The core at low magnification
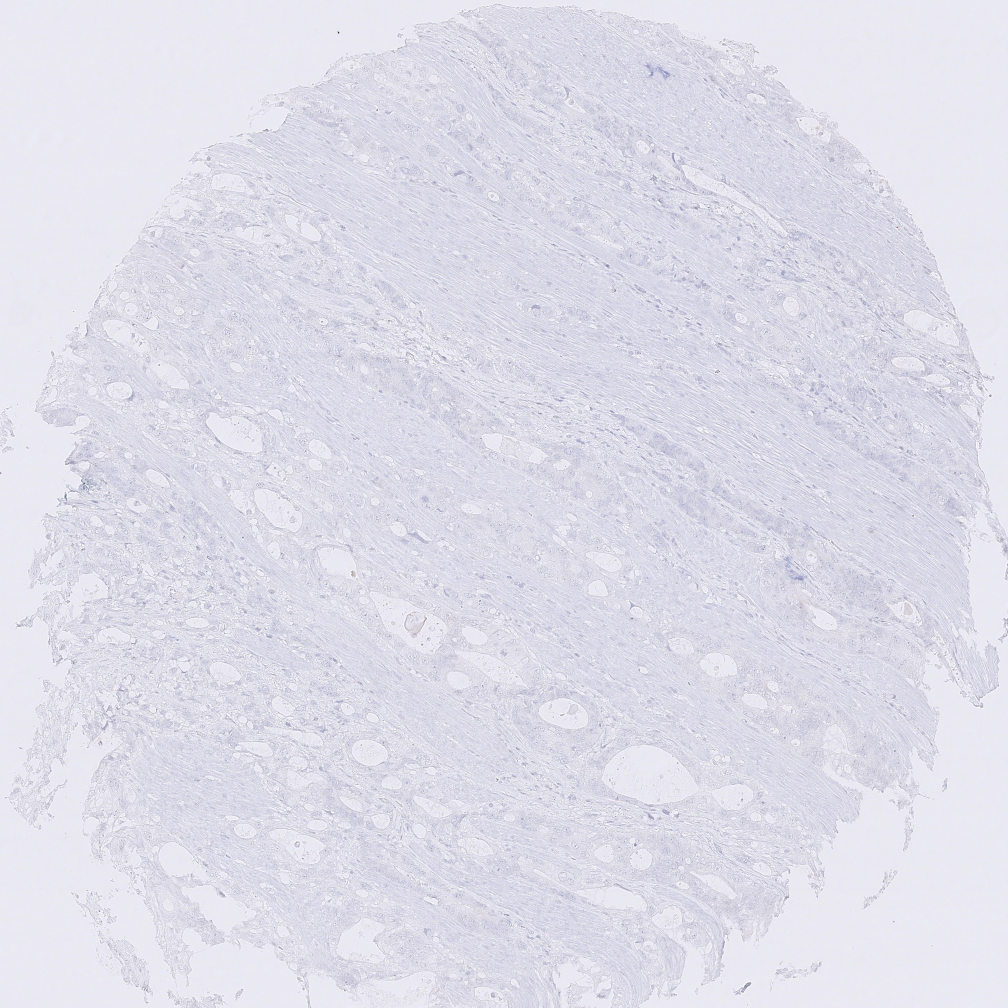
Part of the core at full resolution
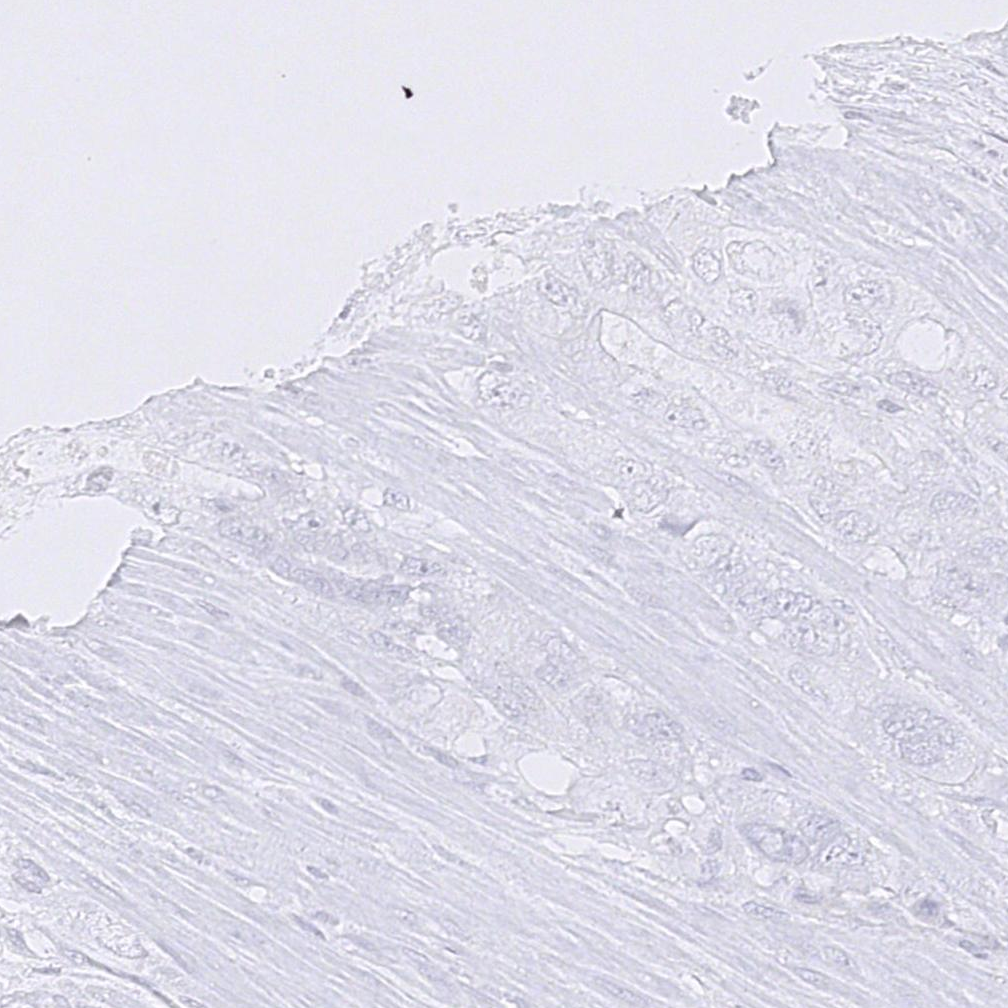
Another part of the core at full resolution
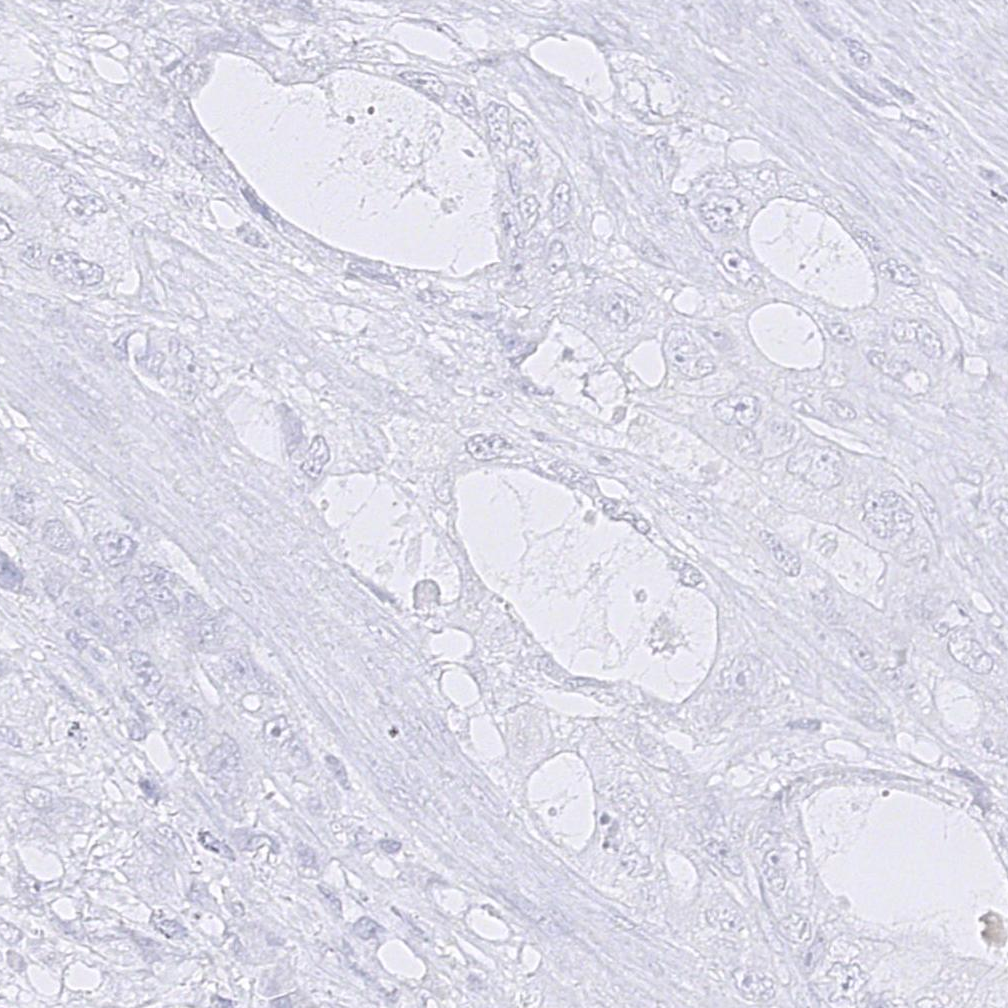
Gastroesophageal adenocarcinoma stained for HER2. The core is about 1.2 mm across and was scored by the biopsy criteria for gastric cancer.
{"her2_ihc_score": "0", "interpretation": "negative"}